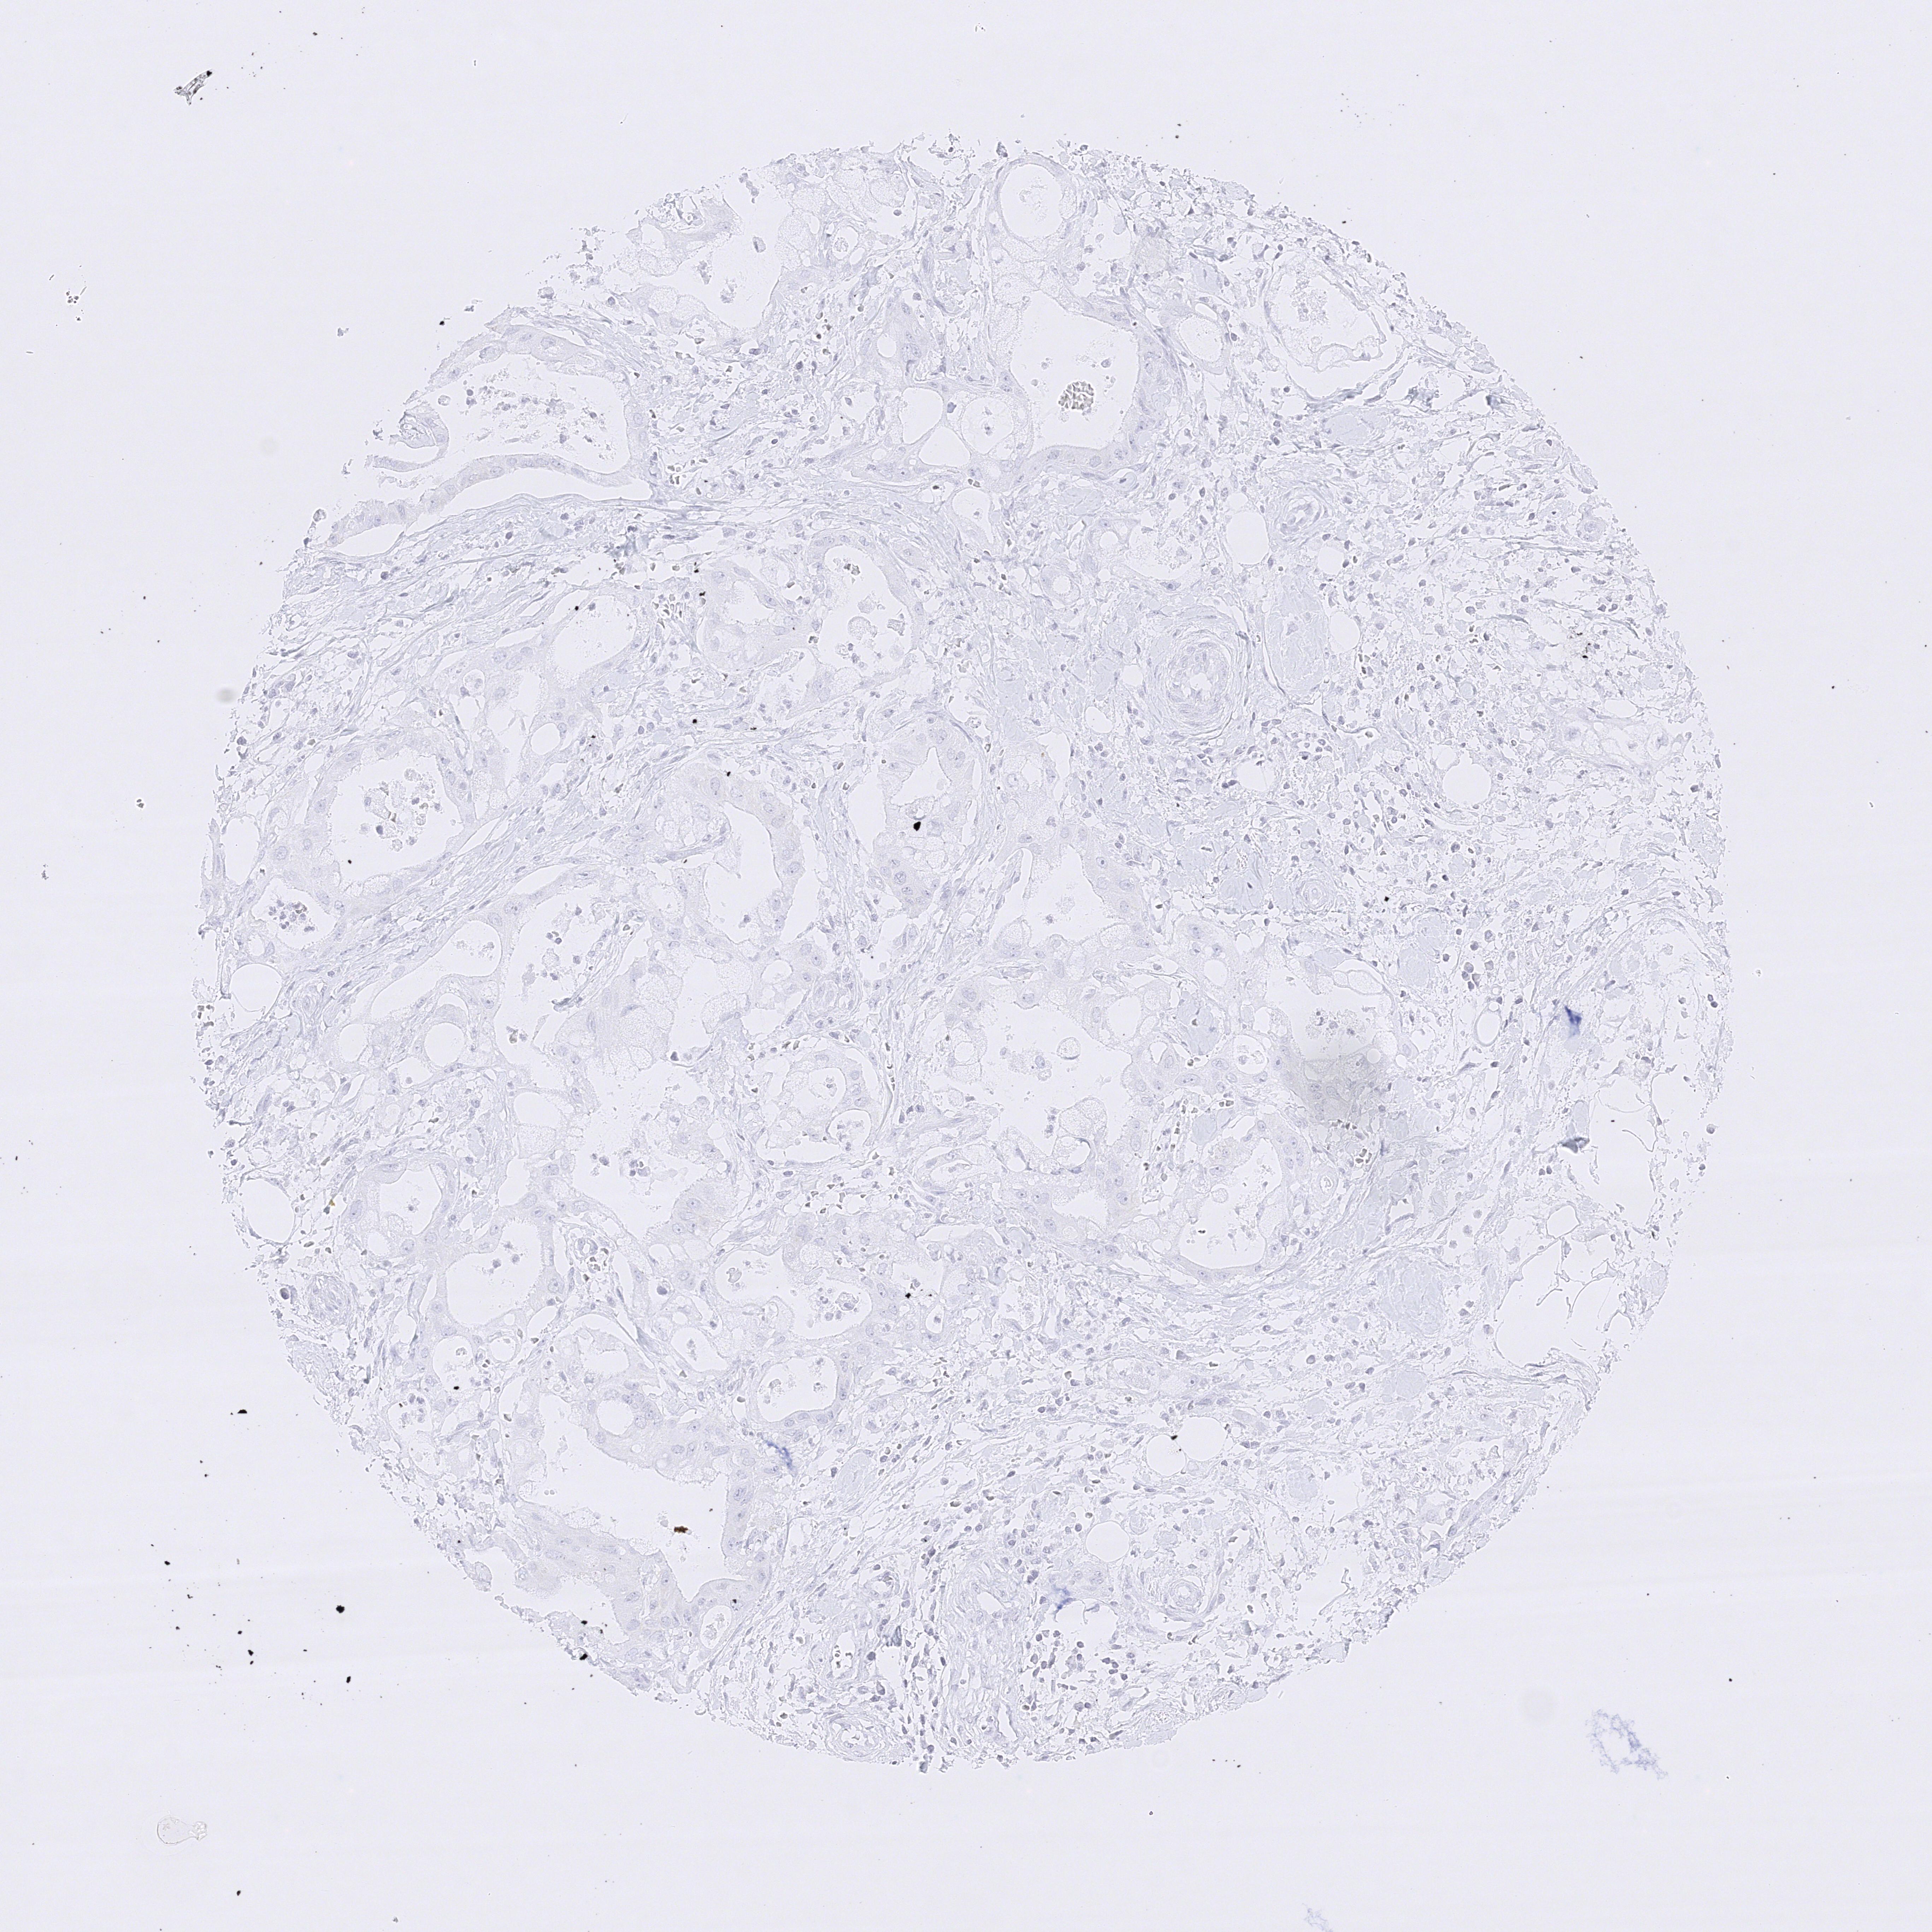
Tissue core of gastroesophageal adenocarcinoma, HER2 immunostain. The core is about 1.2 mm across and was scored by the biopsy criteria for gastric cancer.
IHC score: 0, negative. This score means no group of 5 or more tumor cells with membrane staining.